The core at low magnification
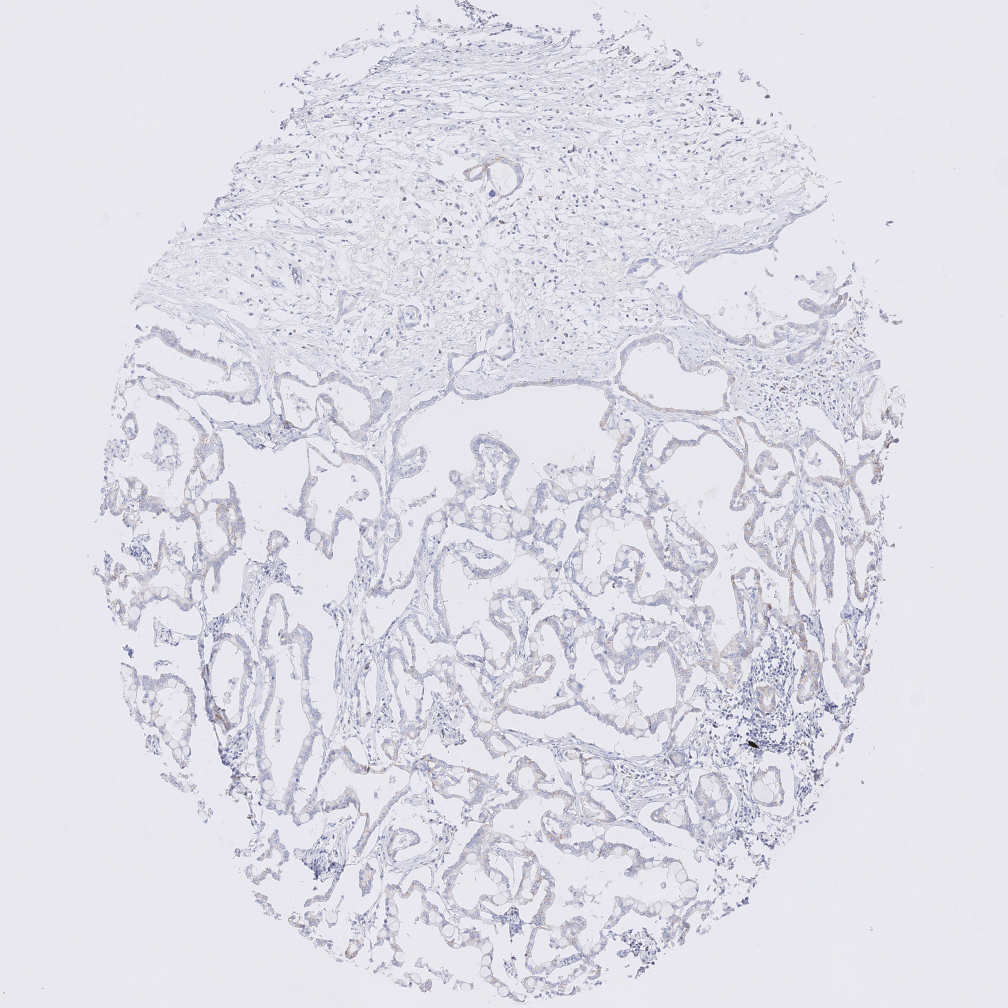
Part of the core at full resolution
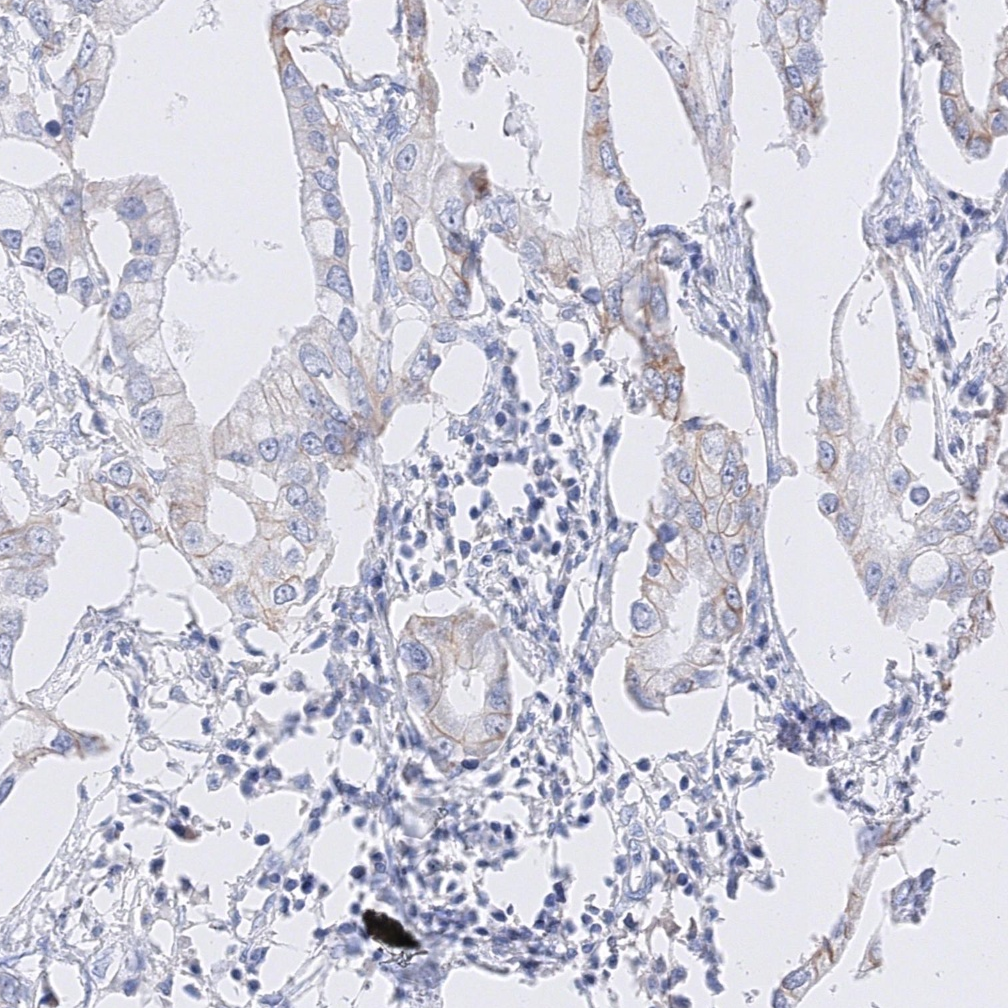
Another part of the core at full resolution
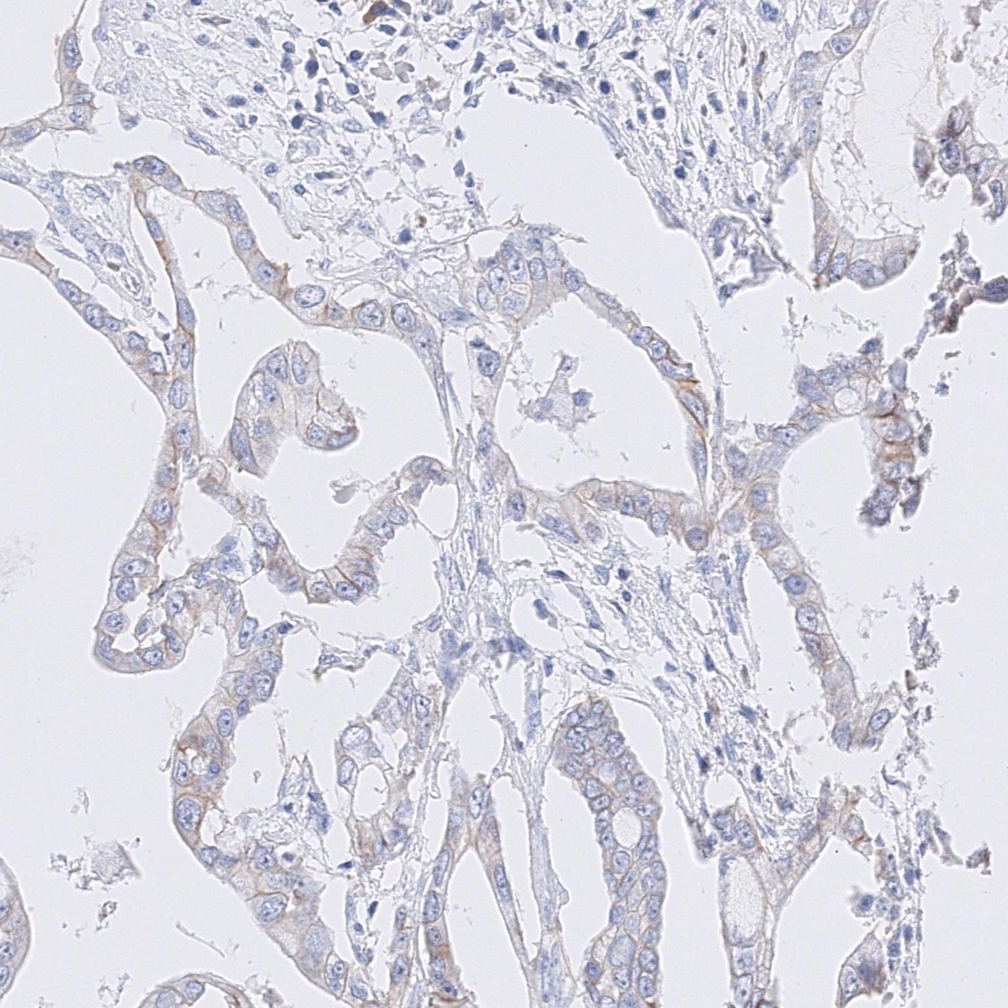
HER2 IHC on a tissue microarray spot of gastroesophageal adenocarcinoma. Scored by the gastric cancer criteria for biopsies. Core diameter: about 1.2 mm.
HER2 status: negative